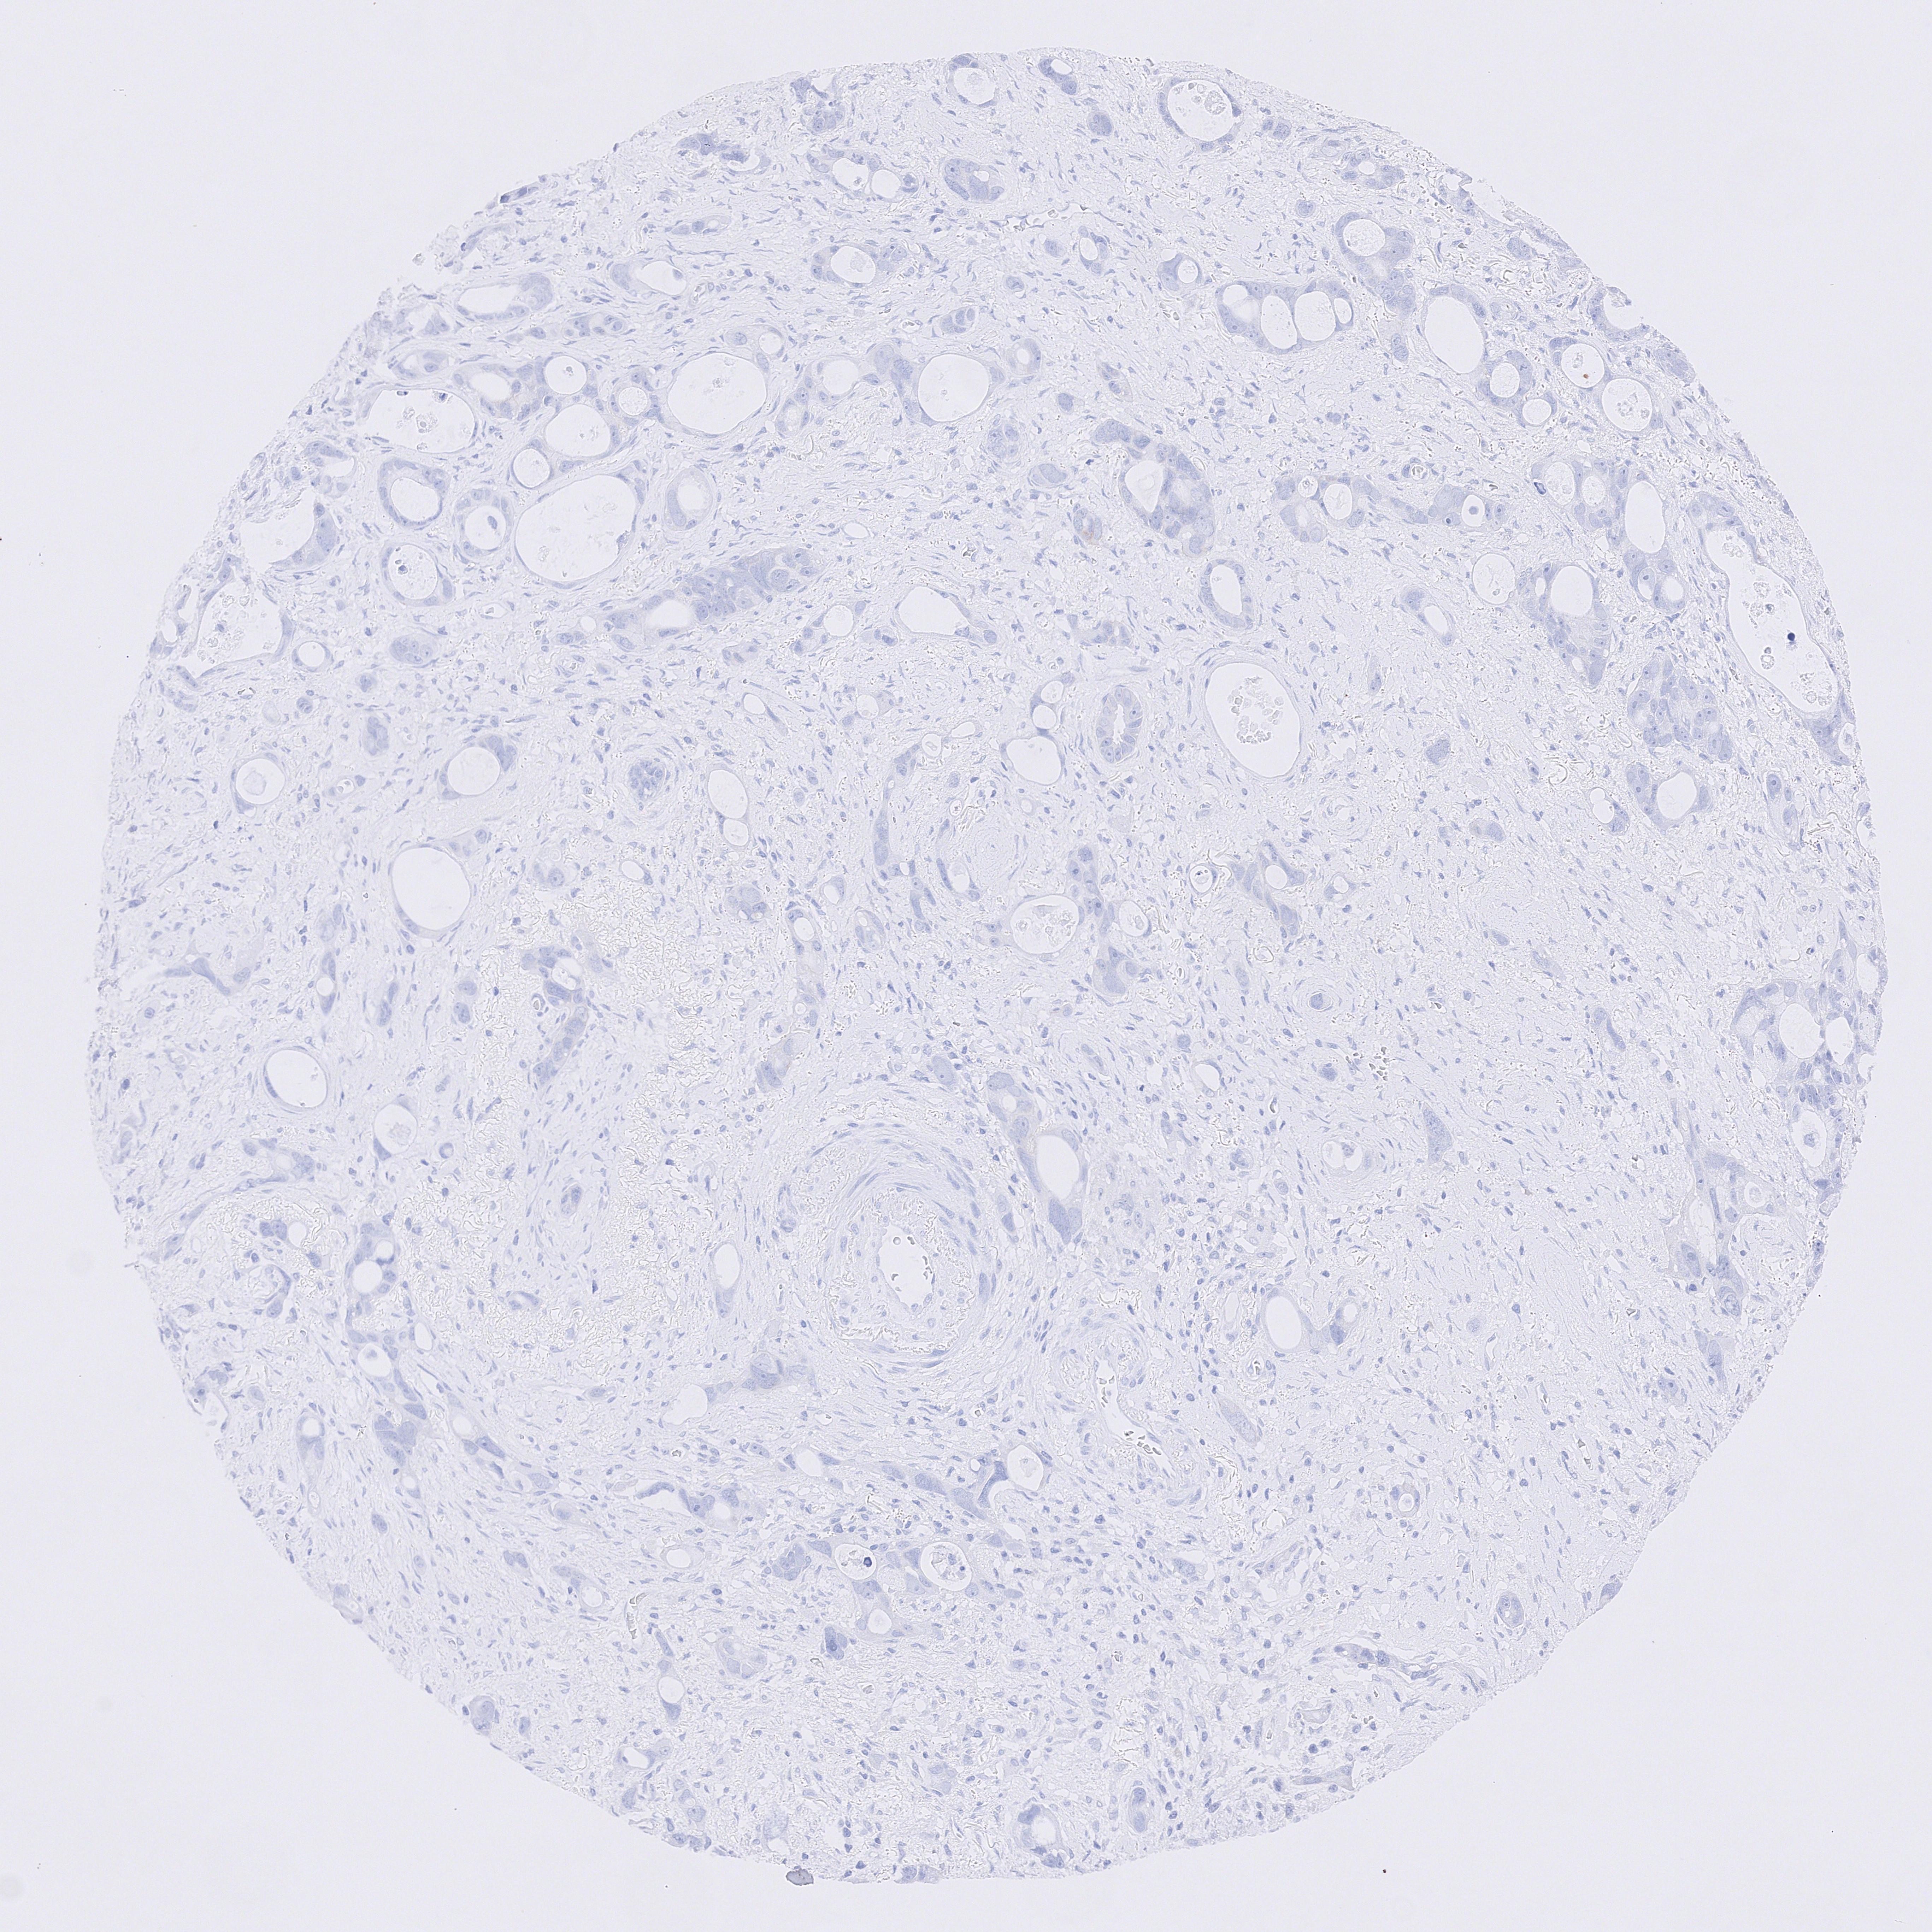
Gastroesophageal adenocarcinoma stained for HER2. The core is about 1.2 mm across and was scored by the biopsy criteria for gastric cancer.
IHC score: 0
Interpretation: negative